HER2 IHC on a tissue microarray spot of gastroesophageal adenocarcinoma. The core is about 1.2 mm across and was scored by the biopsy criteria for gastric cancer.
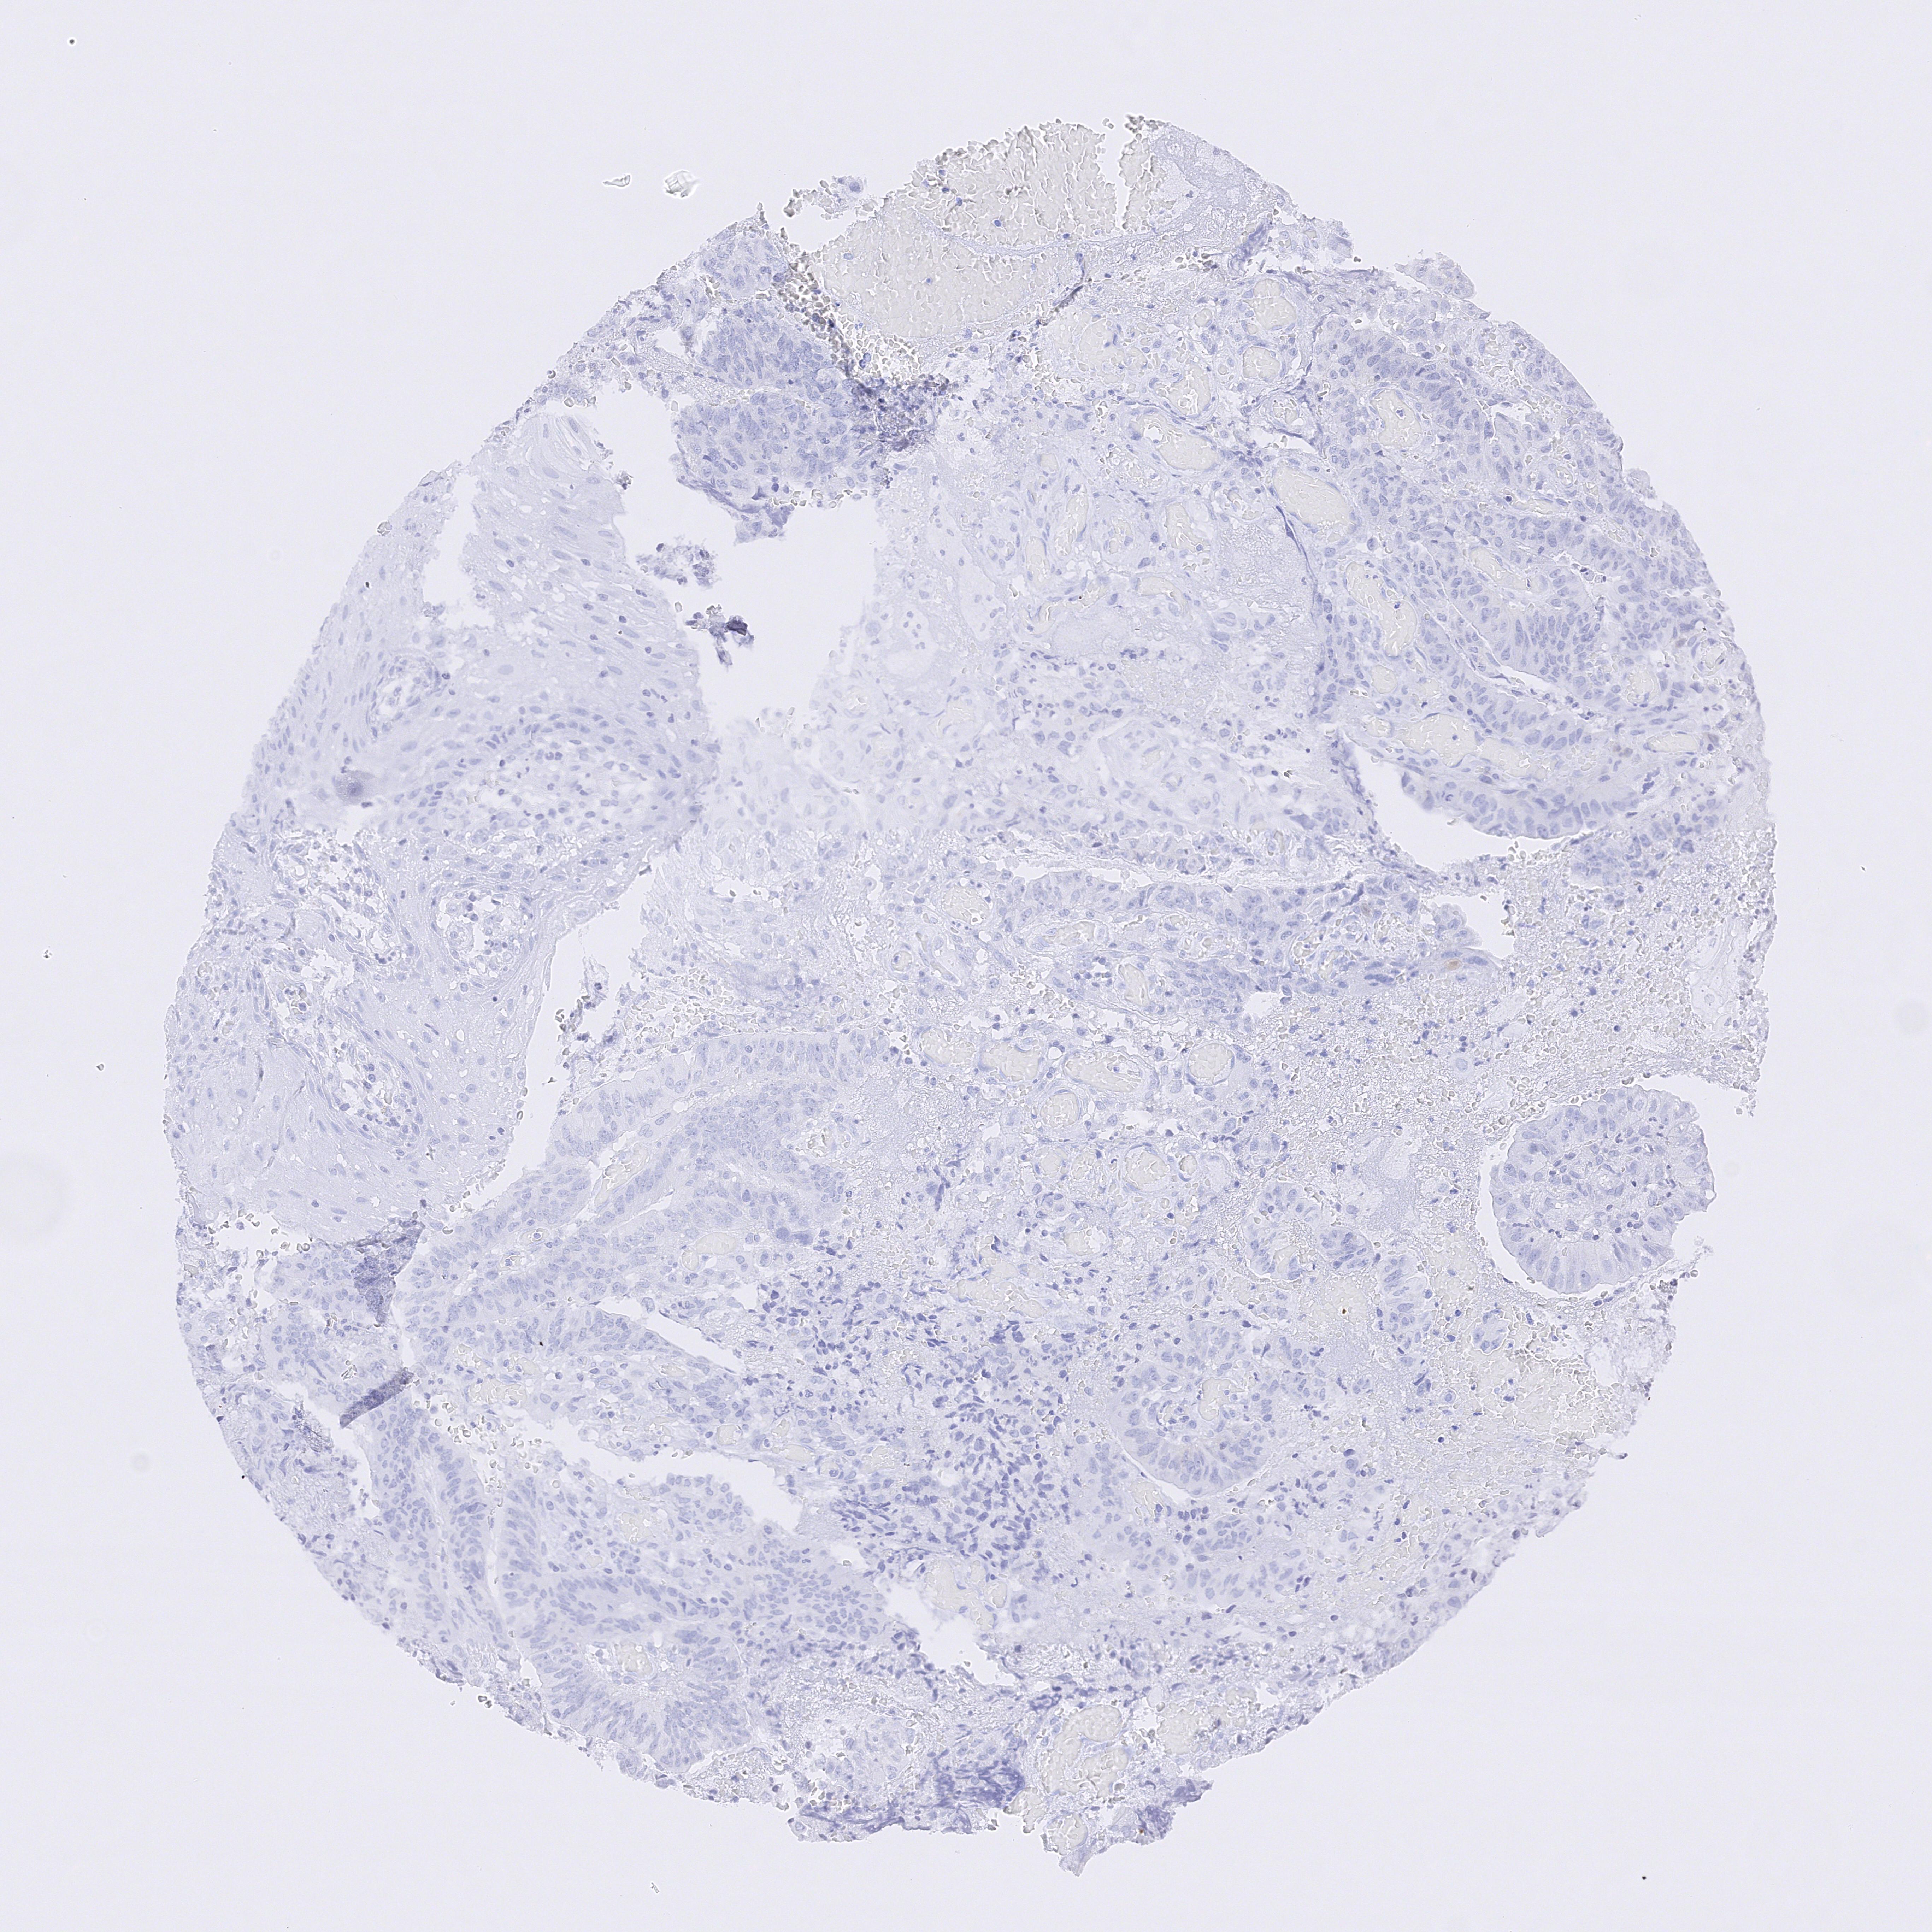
IHC score: 0
Interpretation: negative